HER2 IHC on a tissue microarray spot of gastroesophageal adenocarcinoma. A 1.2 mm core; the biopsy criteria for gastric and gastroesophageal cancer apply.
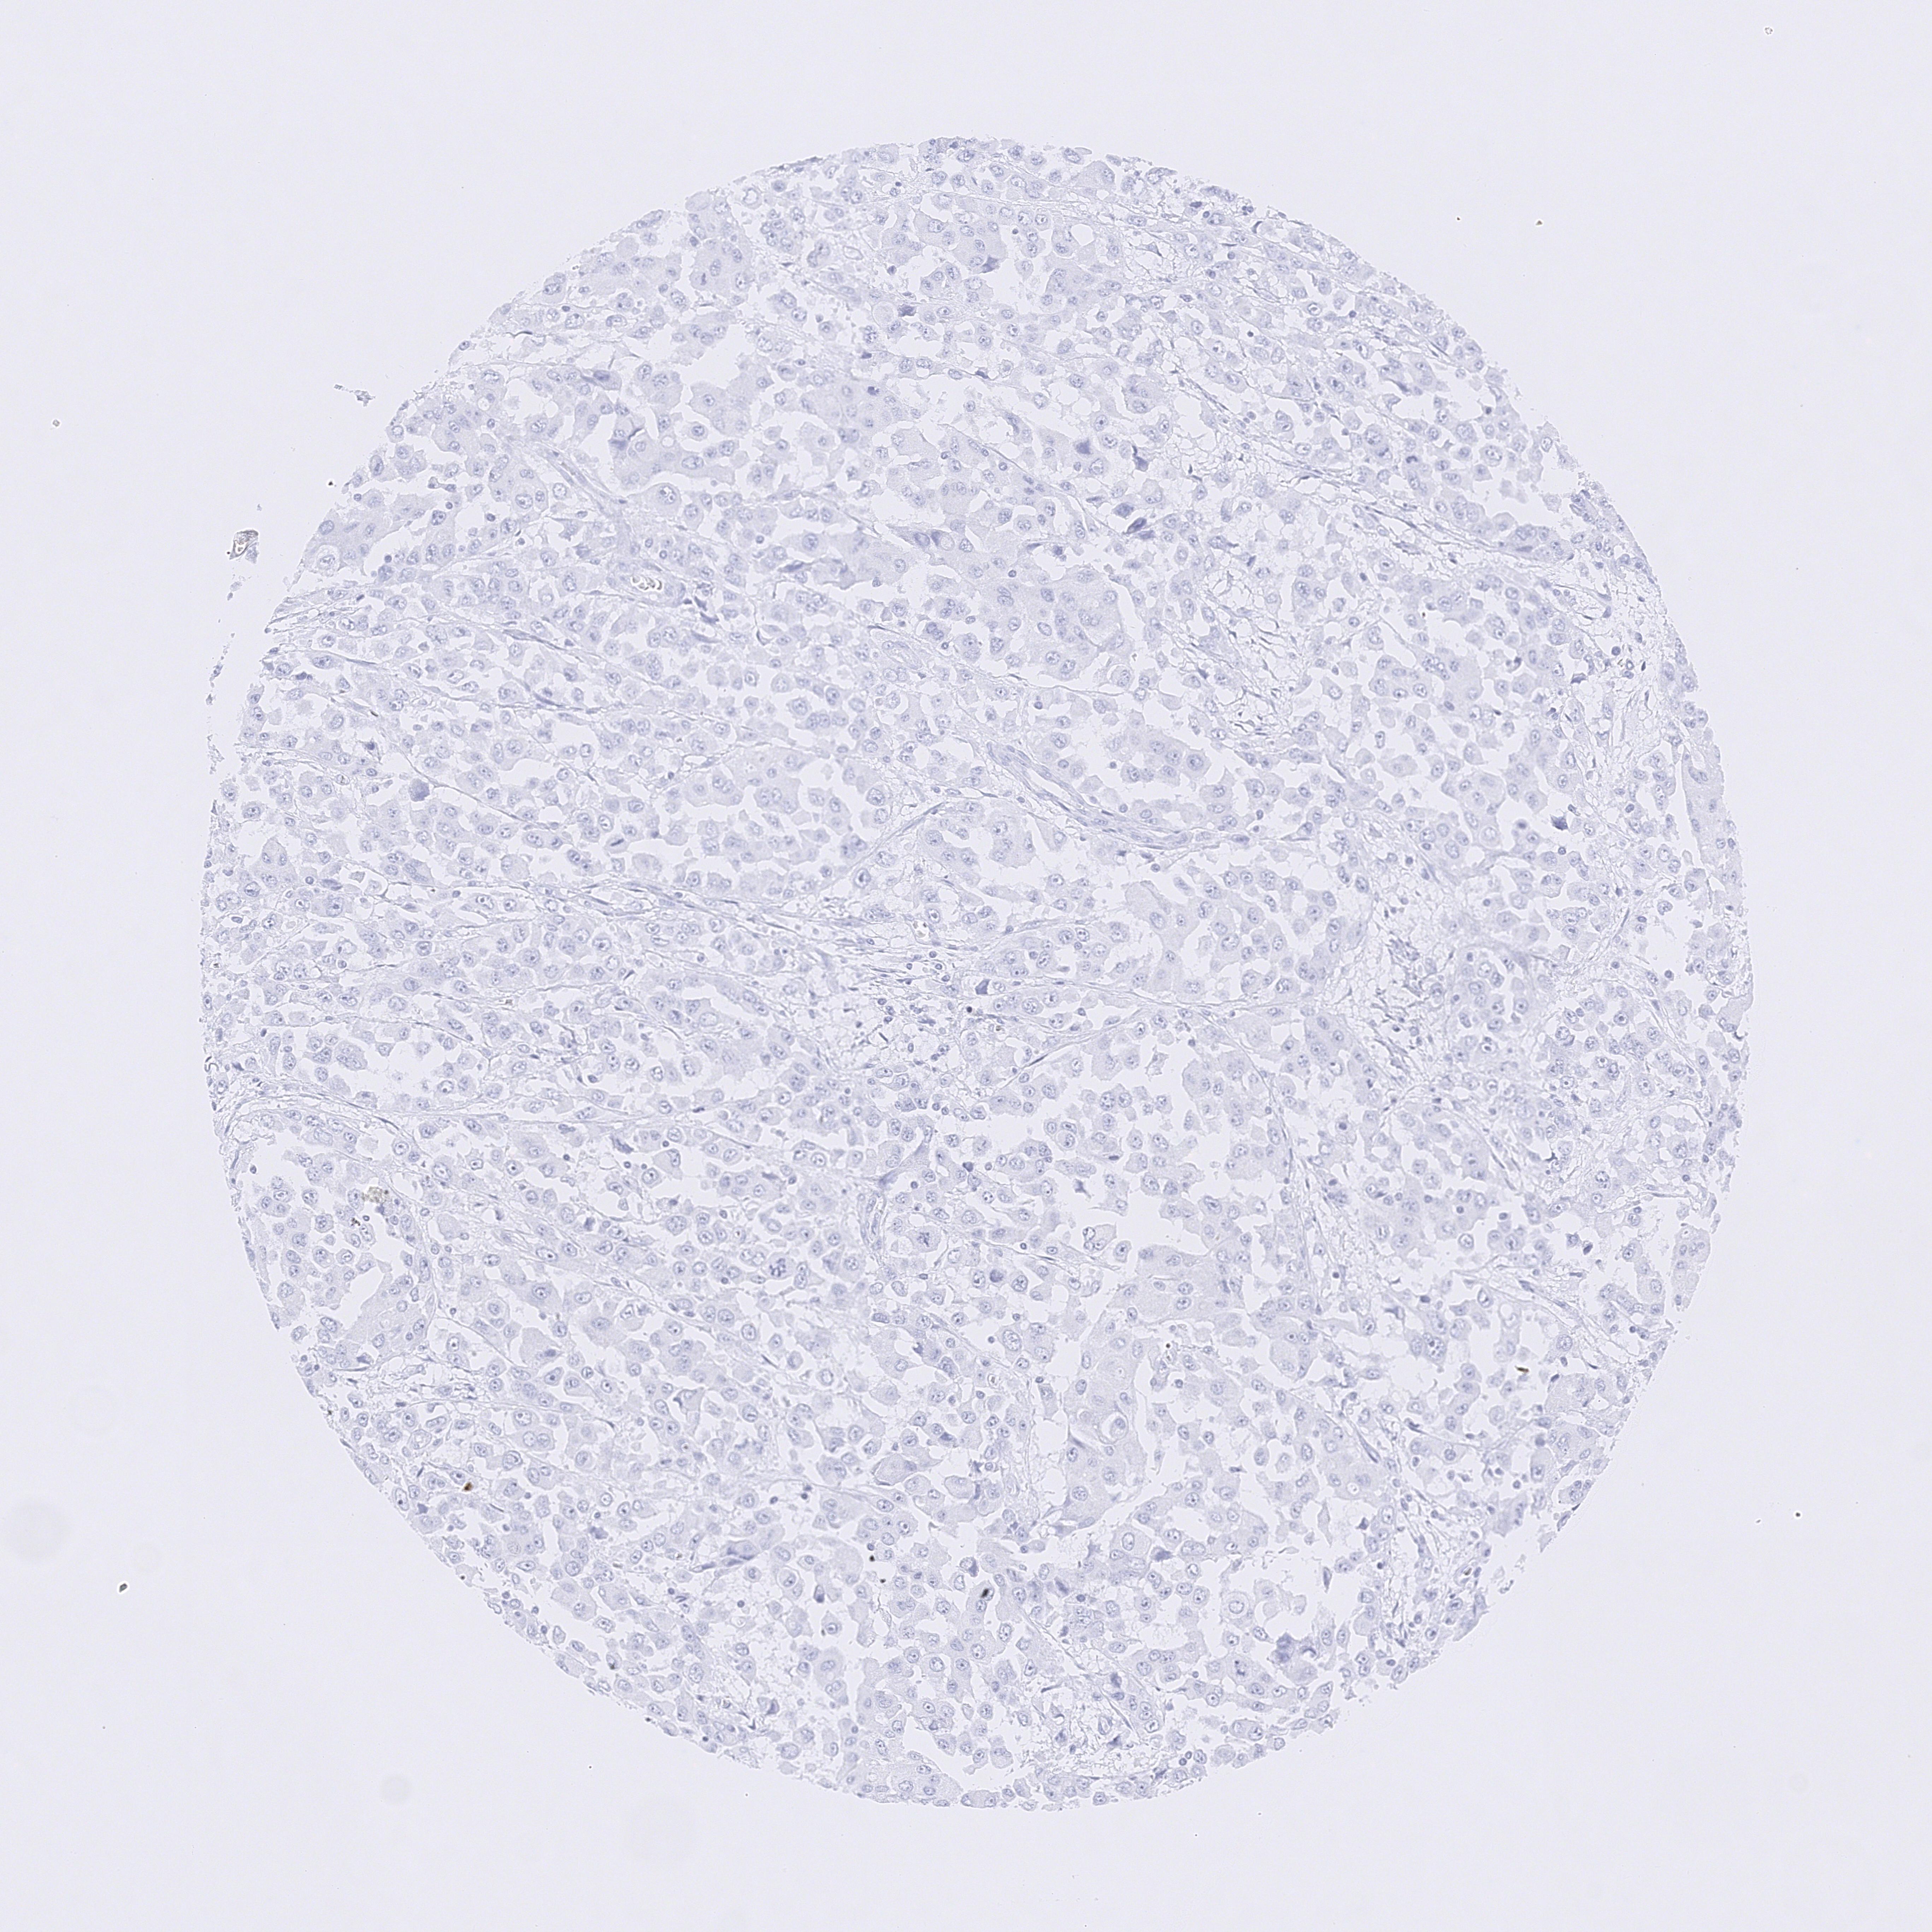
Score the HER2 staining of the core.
IHC score 0, defined as no membrane staining, or staining in fewer than 5 tumor cells. The result is negative.